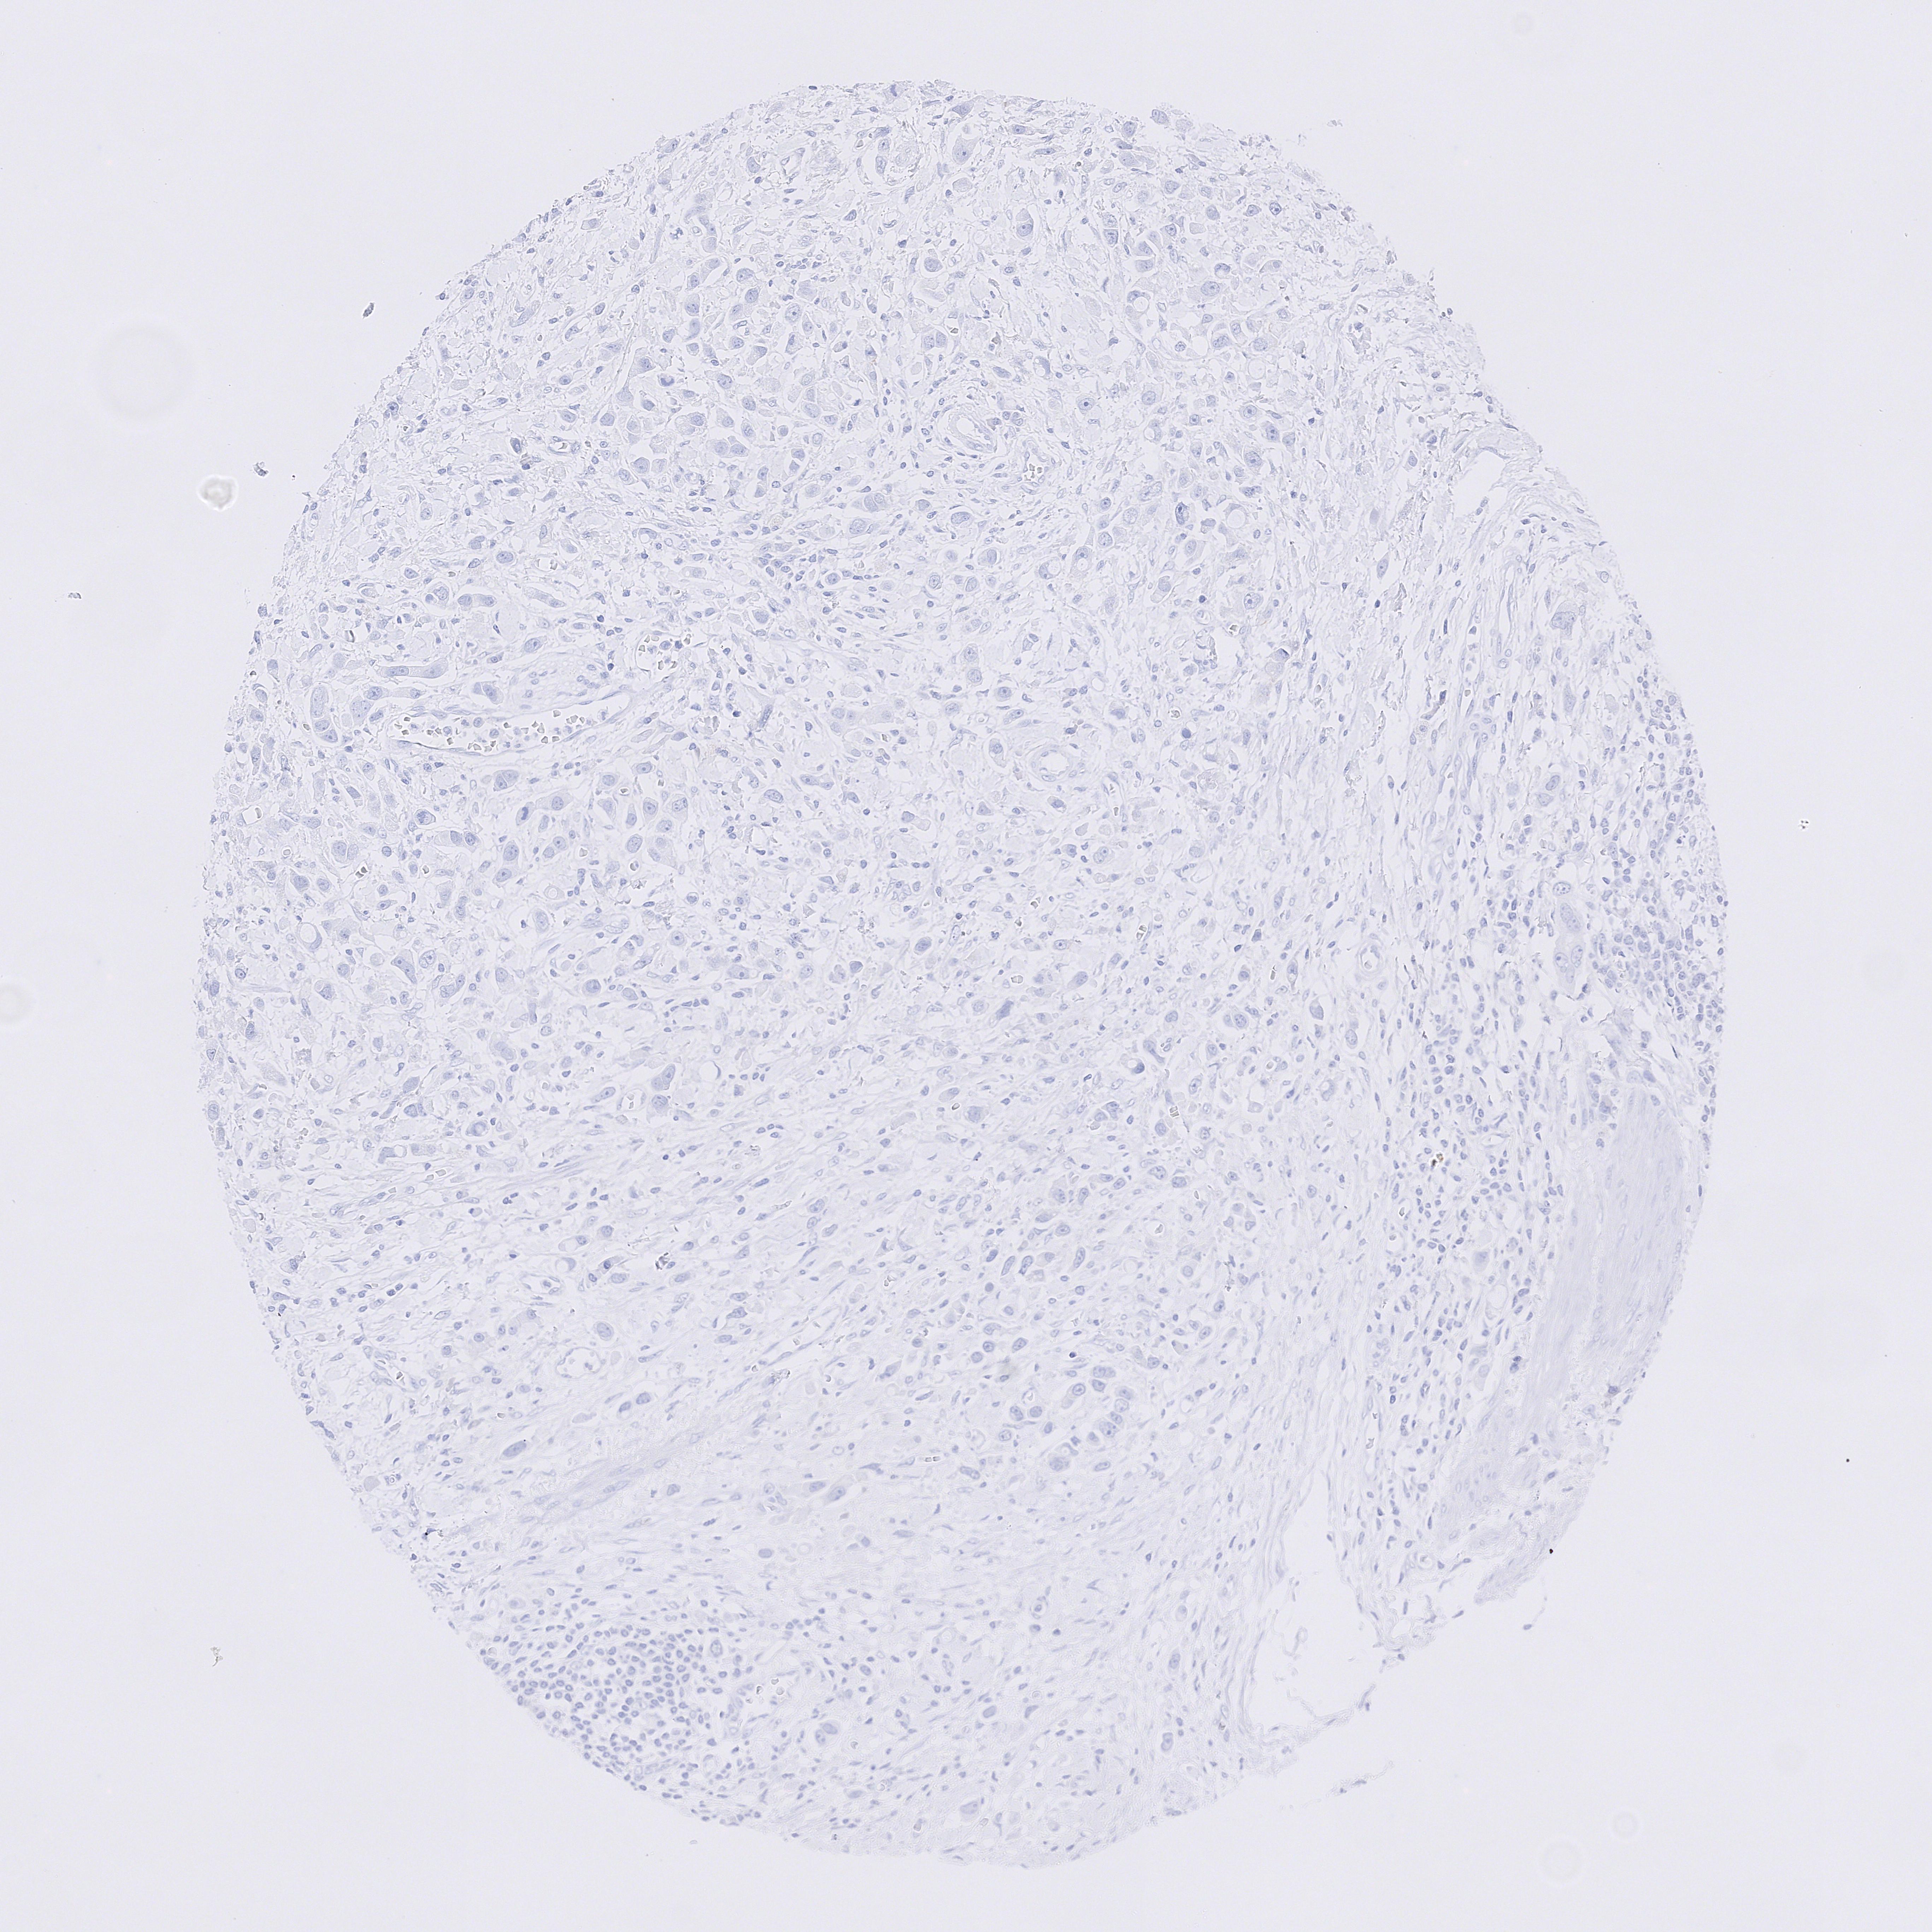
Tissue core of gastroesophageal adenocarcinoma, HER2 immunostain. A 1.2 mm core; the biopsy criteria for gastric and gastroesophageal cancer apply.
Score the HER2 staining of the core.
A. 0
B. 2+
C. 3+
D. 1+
A. 0